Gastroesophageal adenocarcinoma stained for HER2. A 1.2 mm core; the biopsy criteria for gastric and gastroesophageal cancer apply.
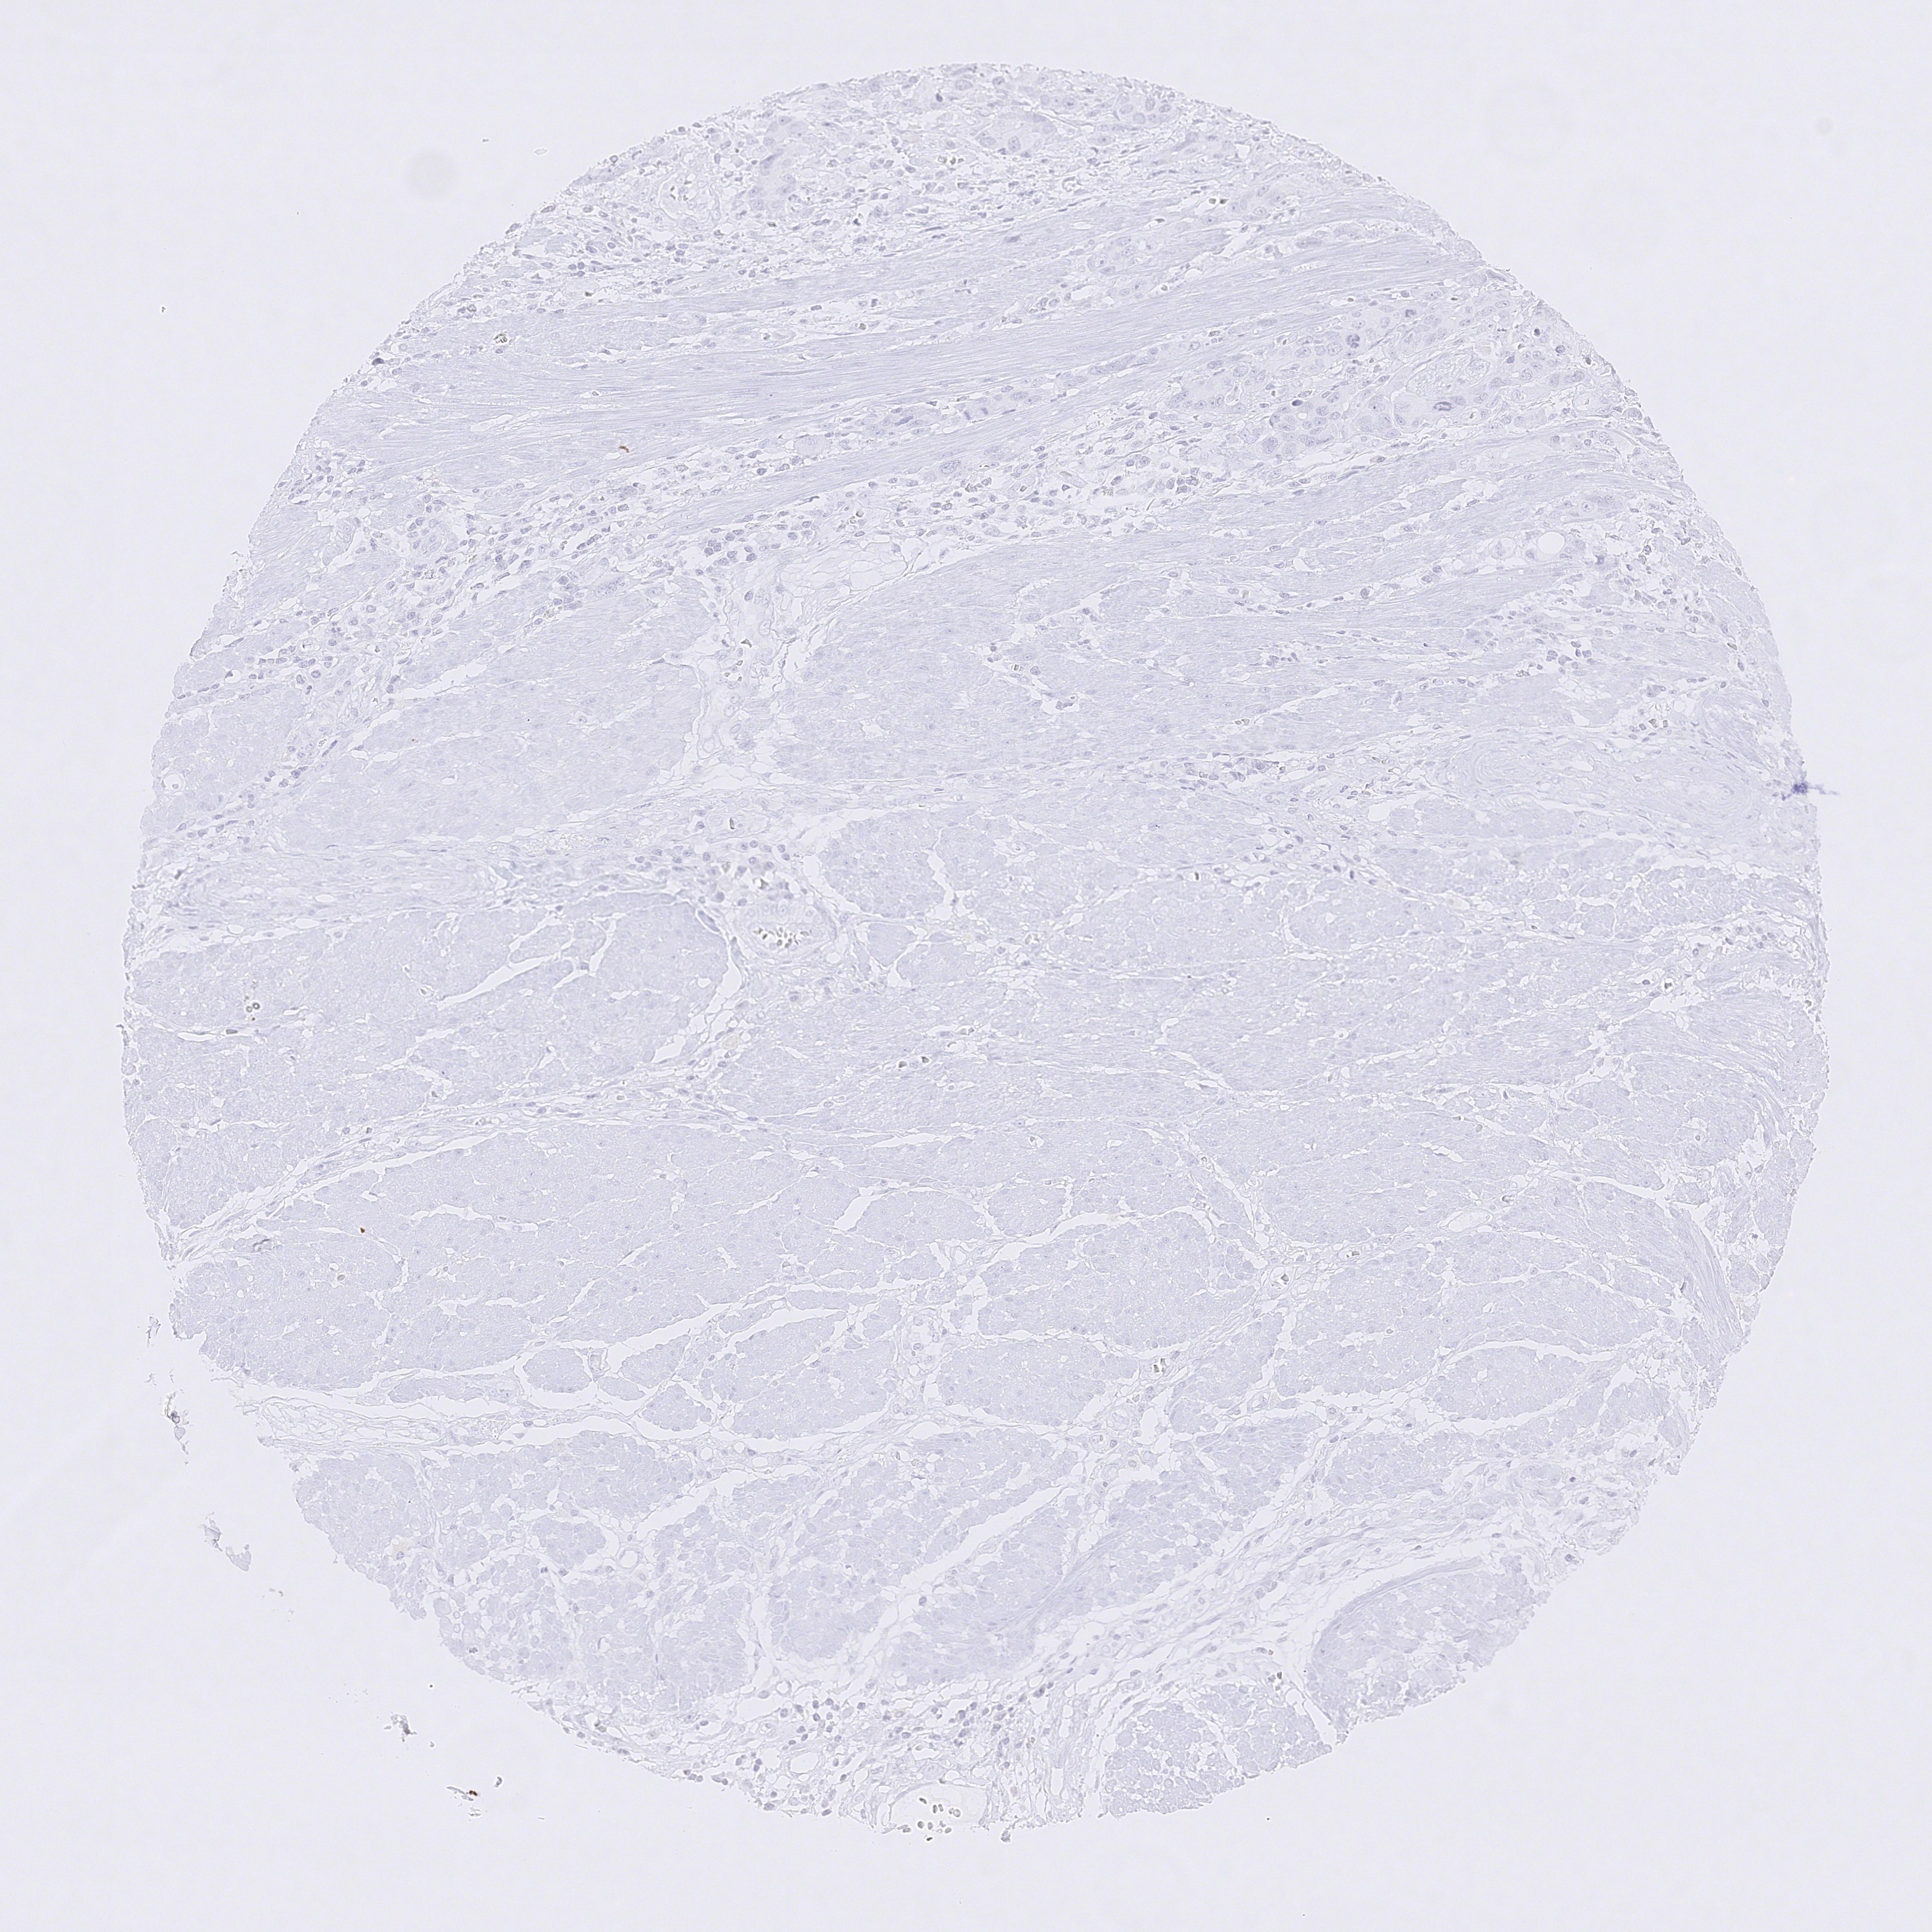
Negative for HER2 by immunohistochemistry (score 0).